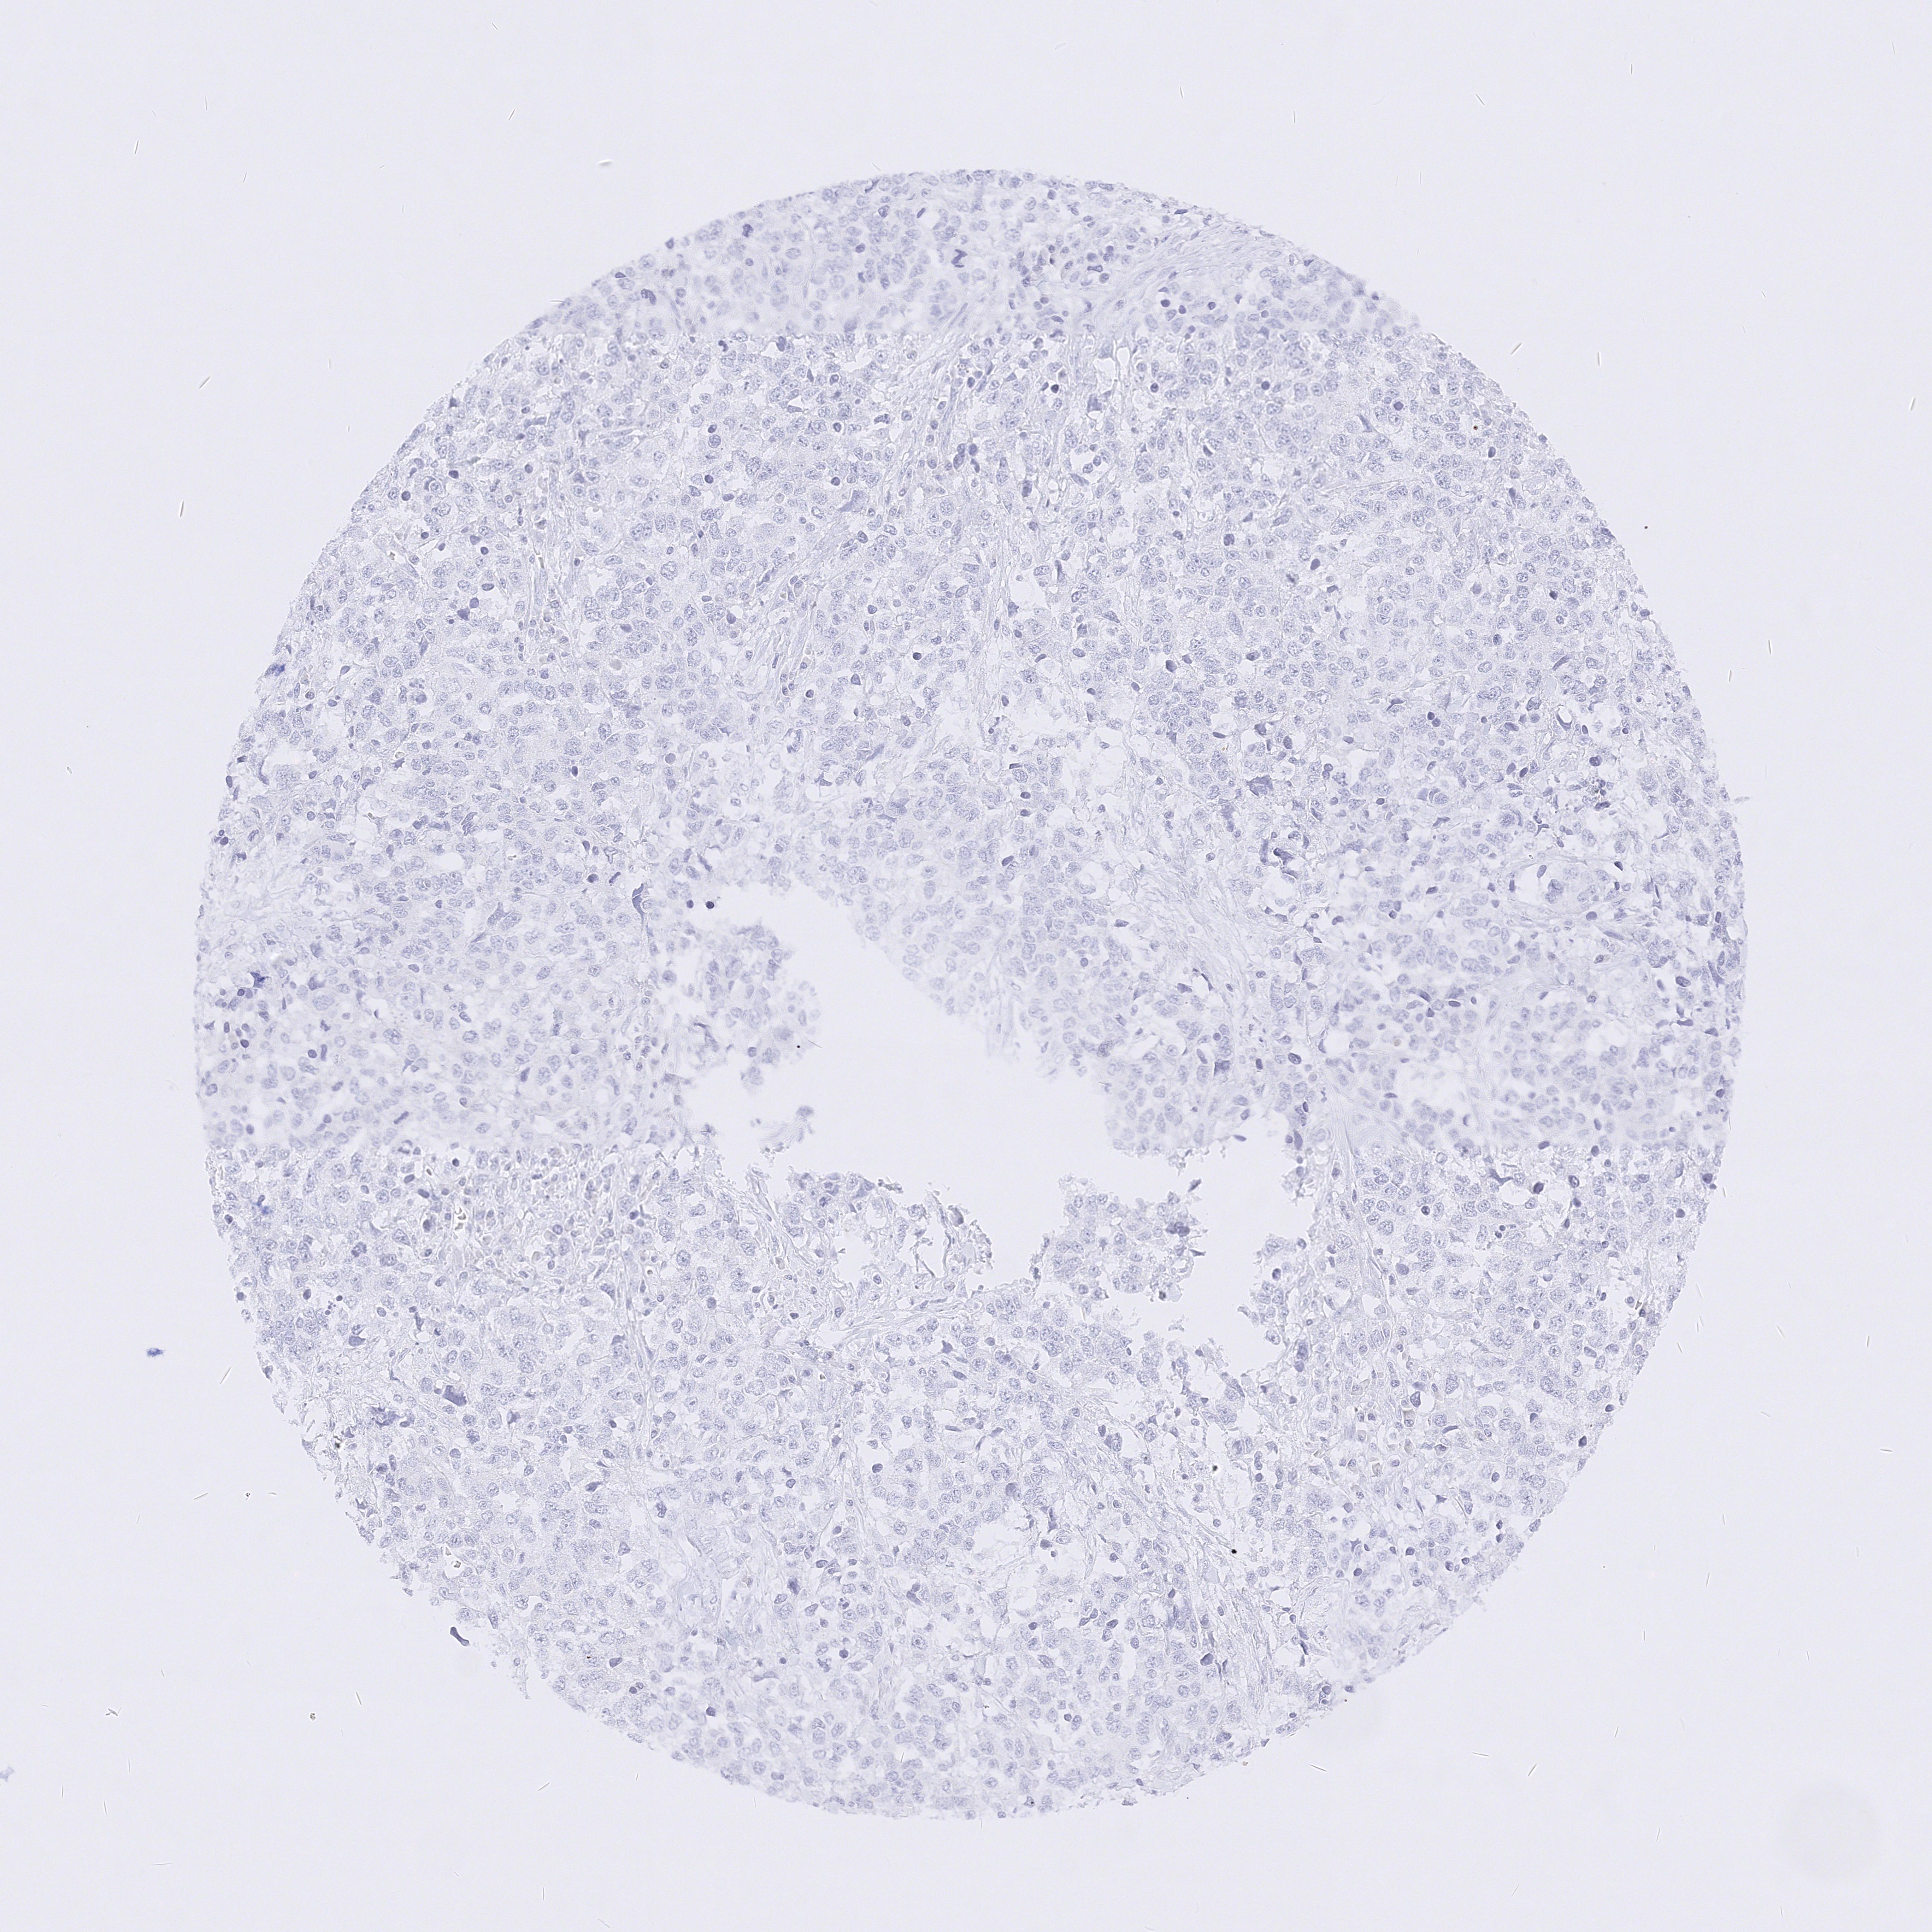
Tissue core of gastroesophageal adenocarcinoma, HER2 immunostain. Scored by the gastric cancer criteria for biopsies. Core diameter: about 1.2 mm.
IHC score: 0 (negative).